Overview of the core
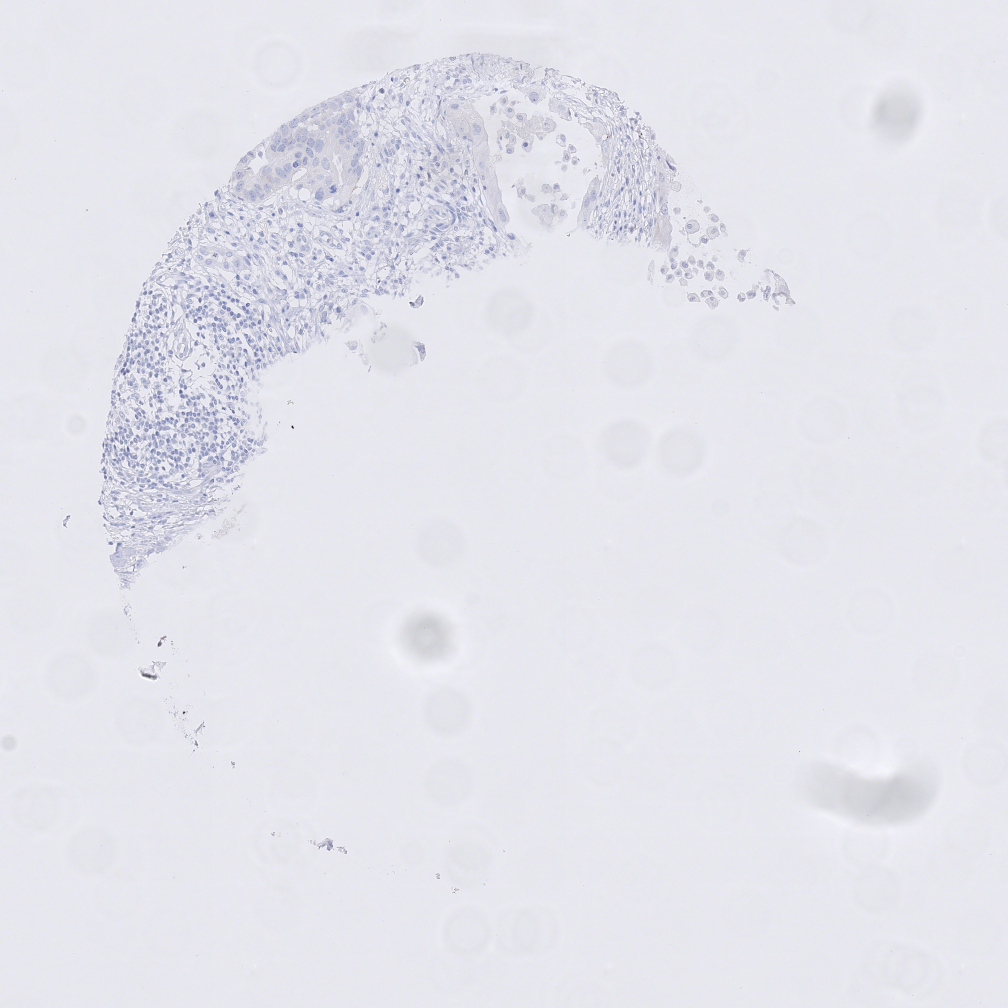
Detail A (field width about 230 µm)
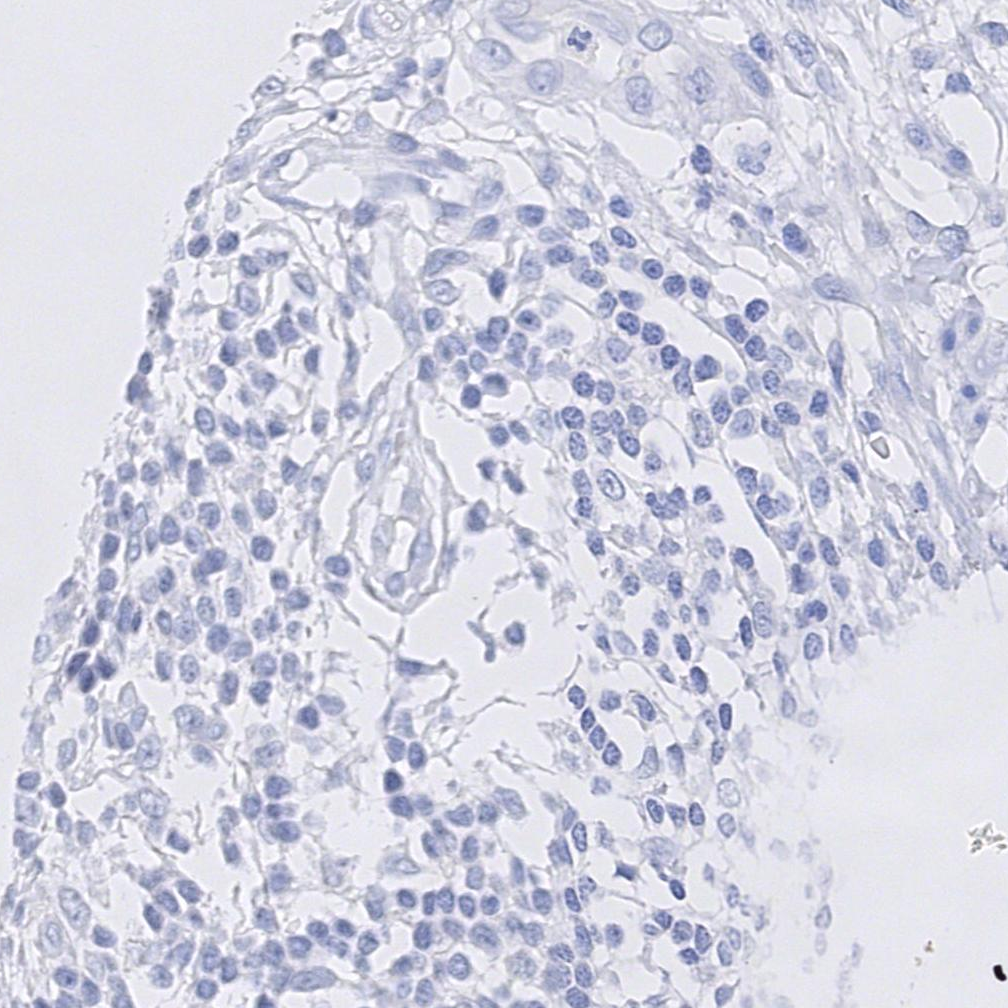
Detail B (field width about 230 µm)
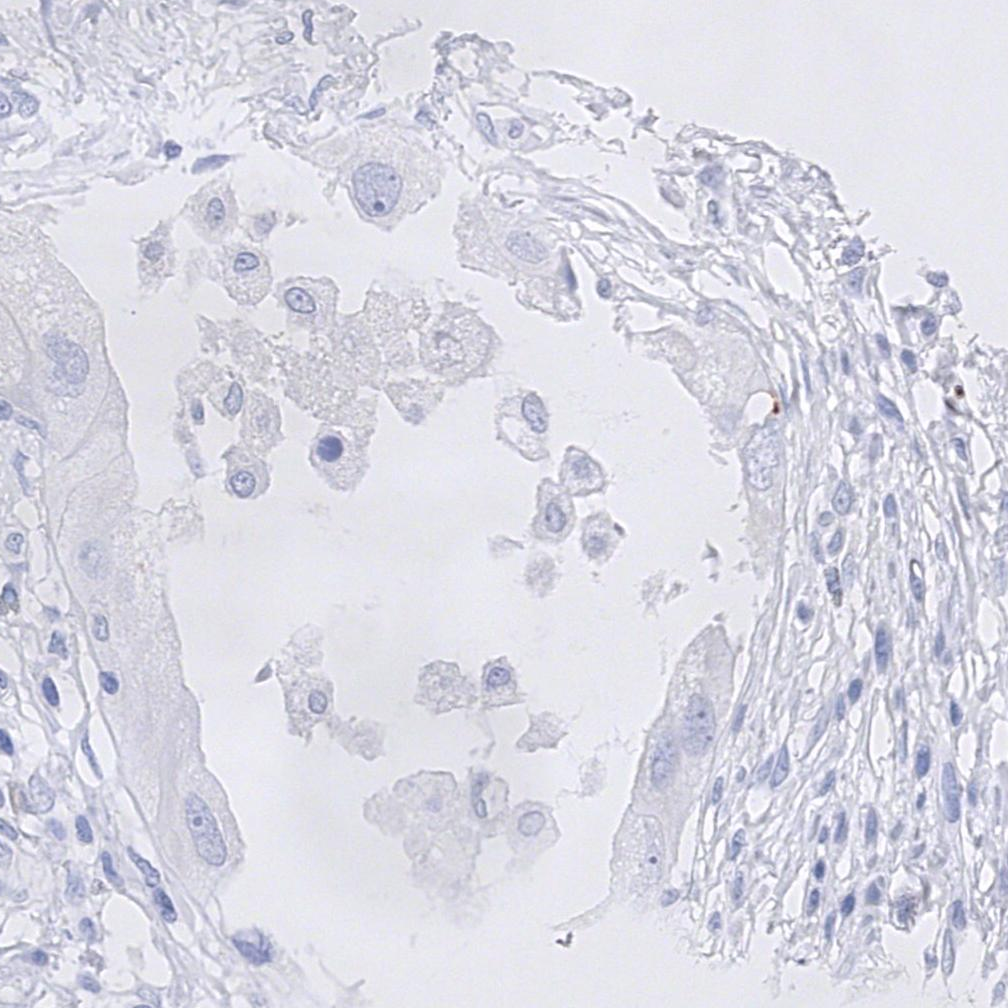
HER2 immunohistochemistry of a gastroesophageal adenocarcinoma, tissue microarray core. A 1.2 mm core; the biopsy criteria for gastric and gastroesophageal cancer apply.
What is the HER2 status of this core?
The core is HER2-negative.